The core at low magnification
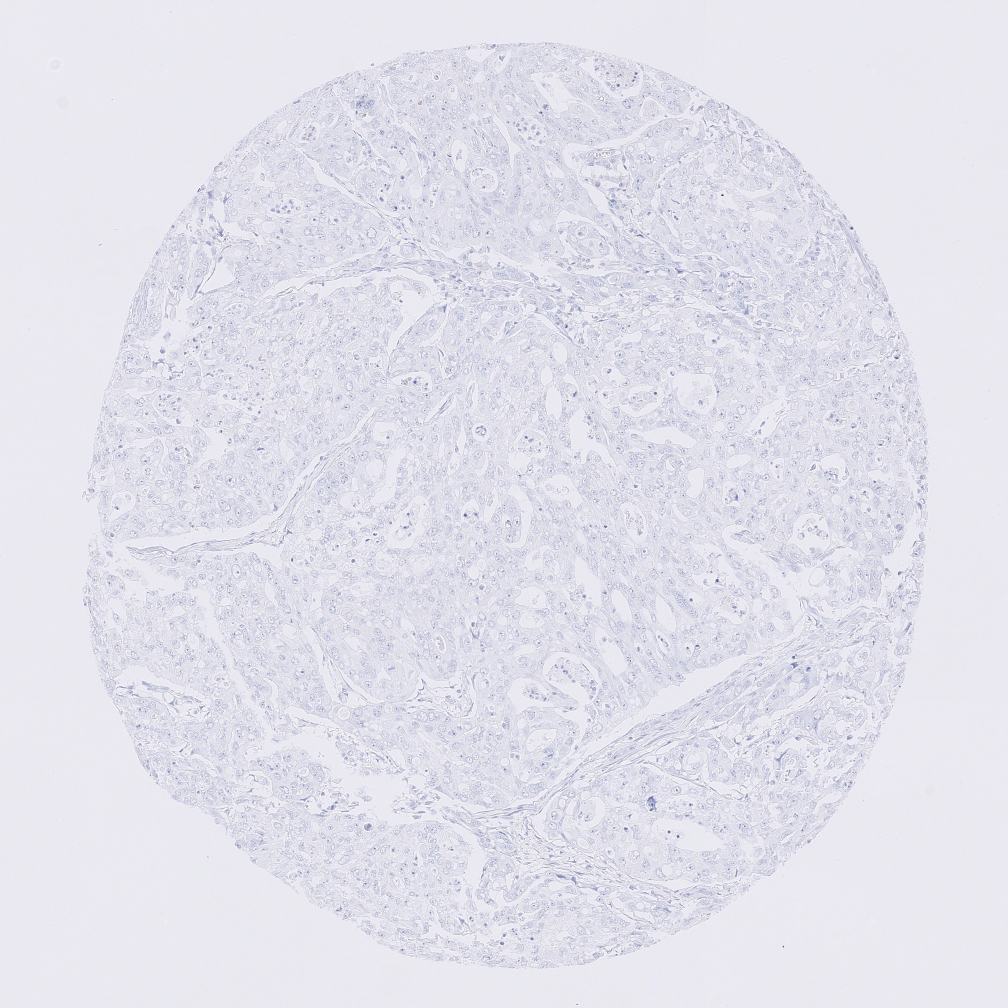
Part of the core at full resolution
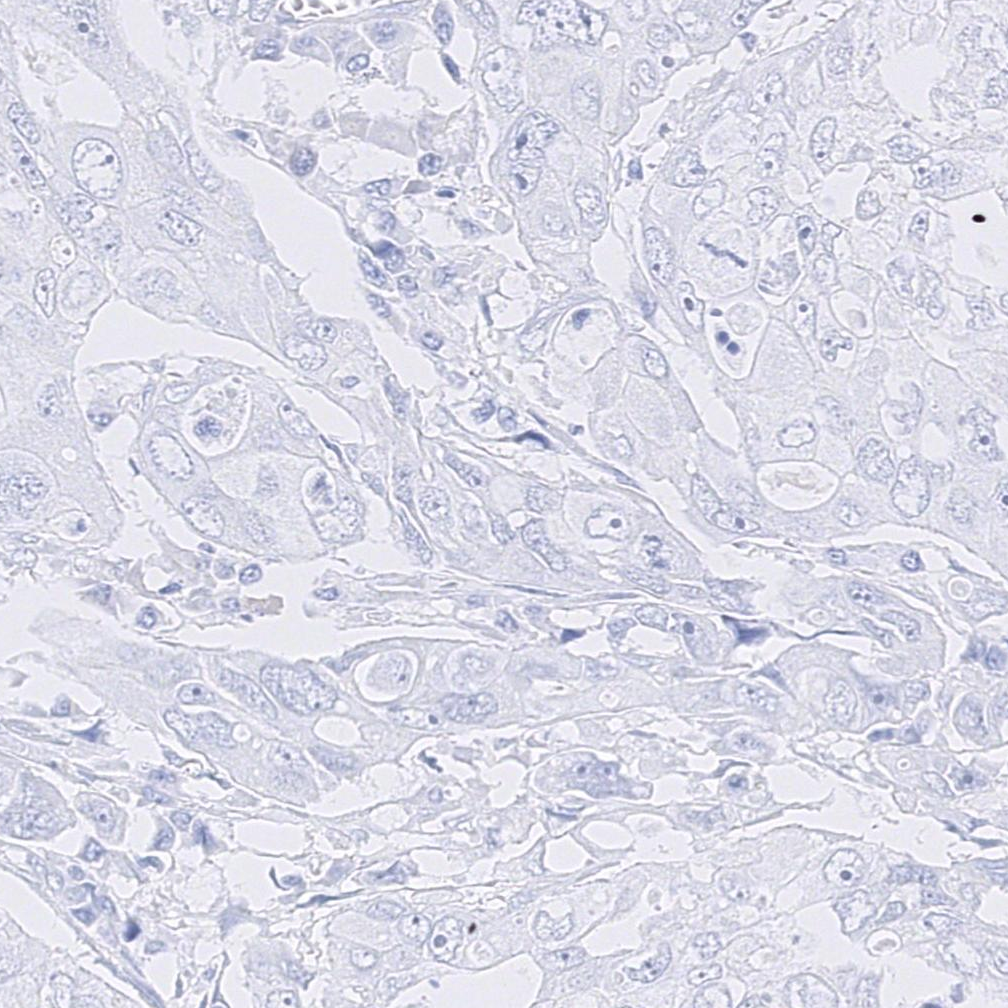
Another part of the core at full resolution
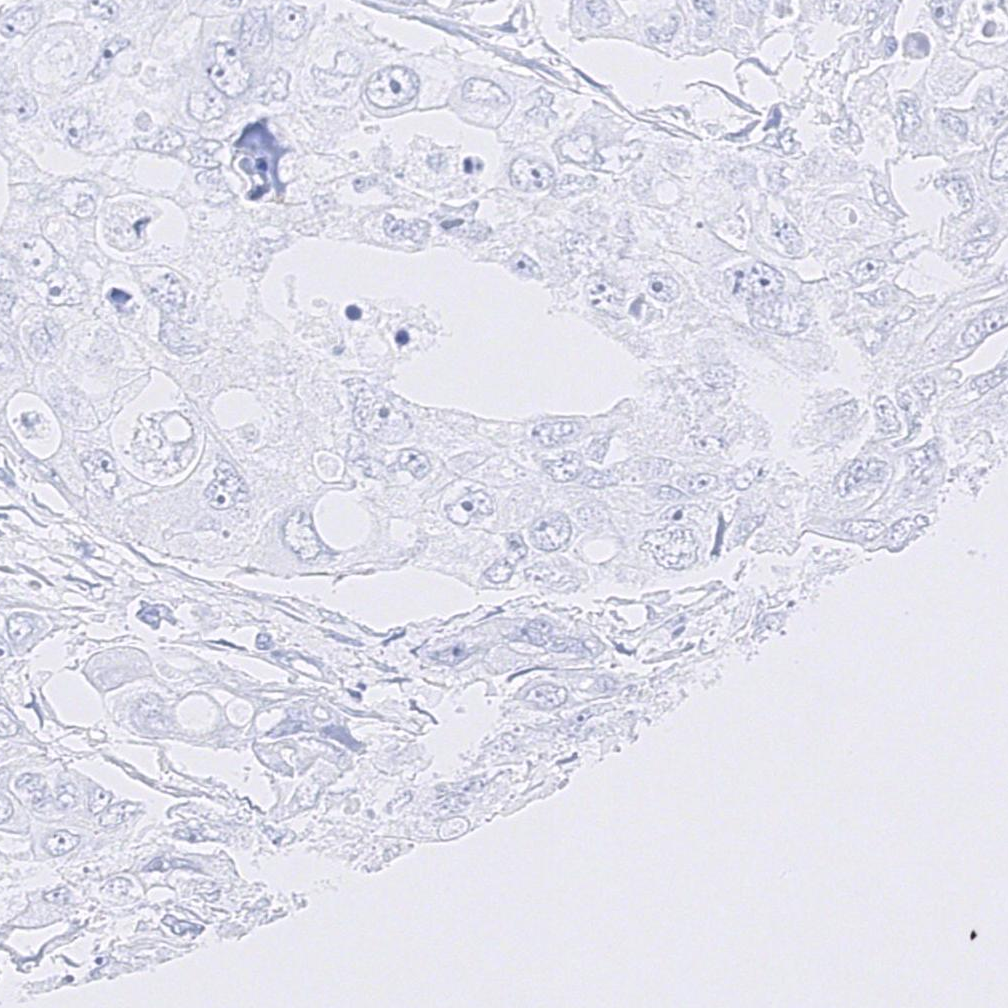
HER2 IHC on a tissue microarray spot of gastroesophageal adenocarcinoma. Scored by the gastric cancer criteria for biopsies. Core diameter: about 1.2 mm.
IHC score: 0
Interpretation: negative